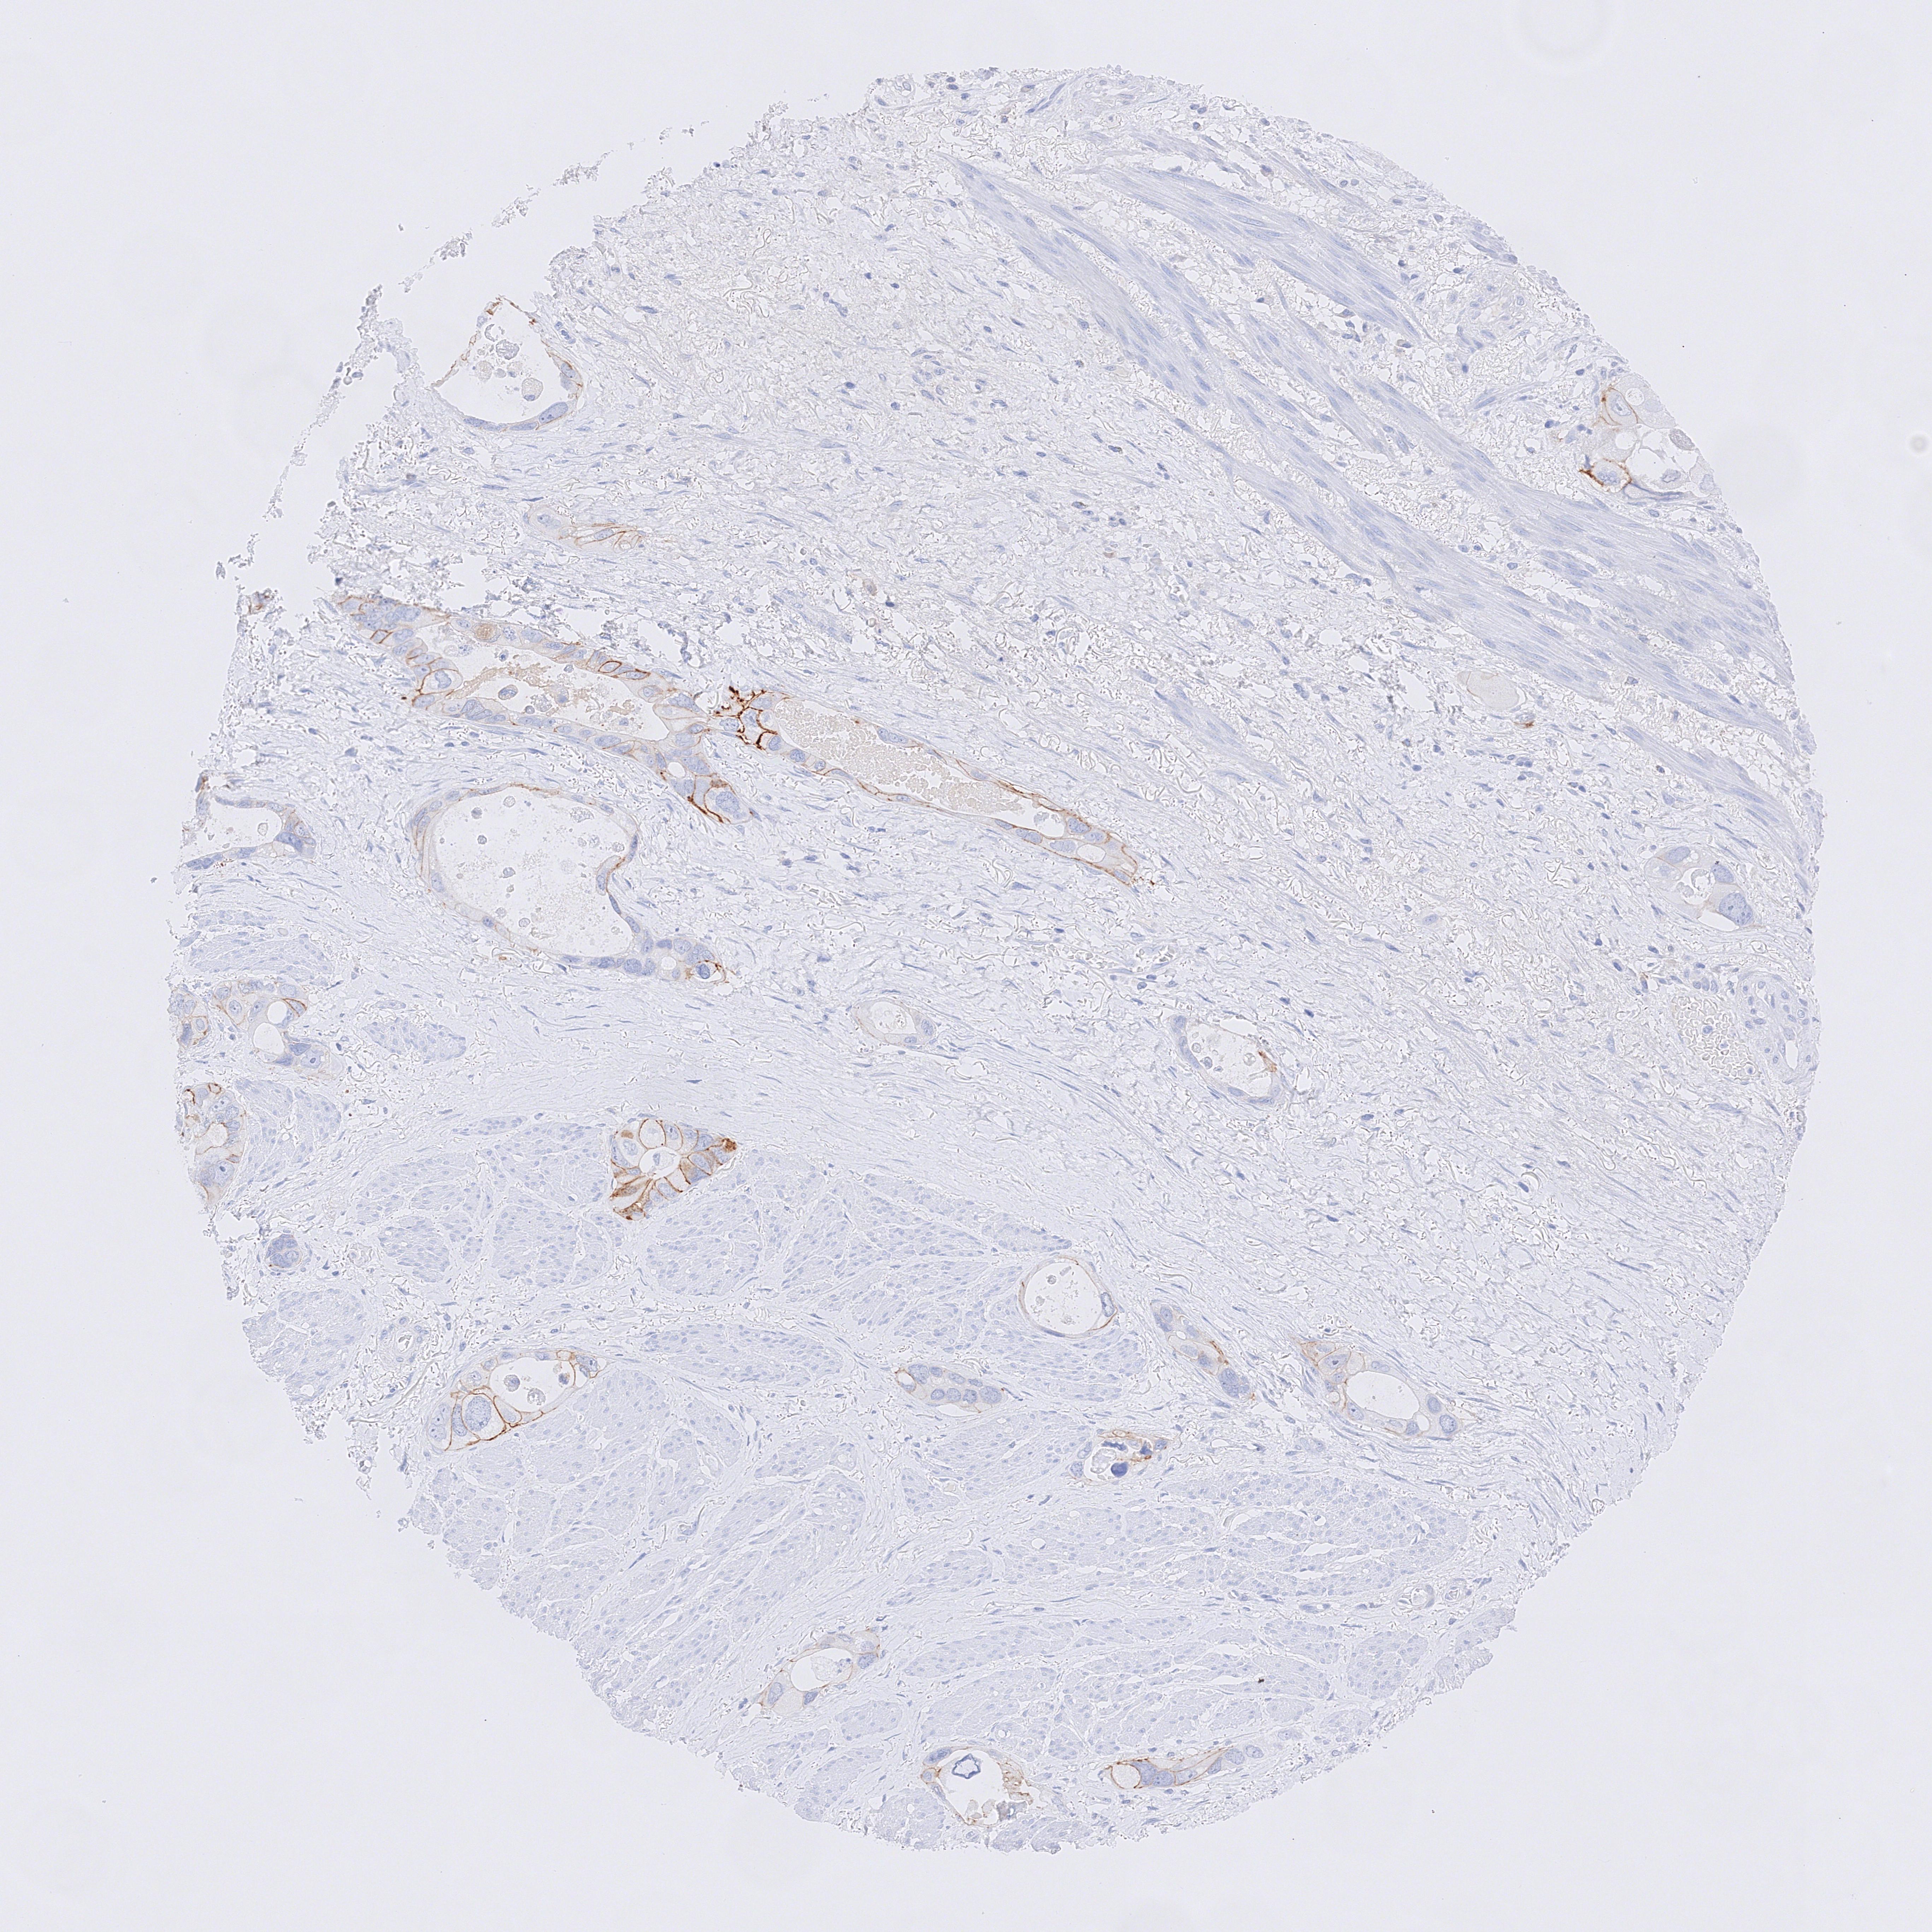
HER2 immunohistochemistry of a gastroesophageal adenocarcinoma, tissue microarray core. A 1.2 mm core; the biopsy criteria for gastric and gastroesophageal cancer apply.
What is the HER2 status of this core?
This core's HER2 status is negative.